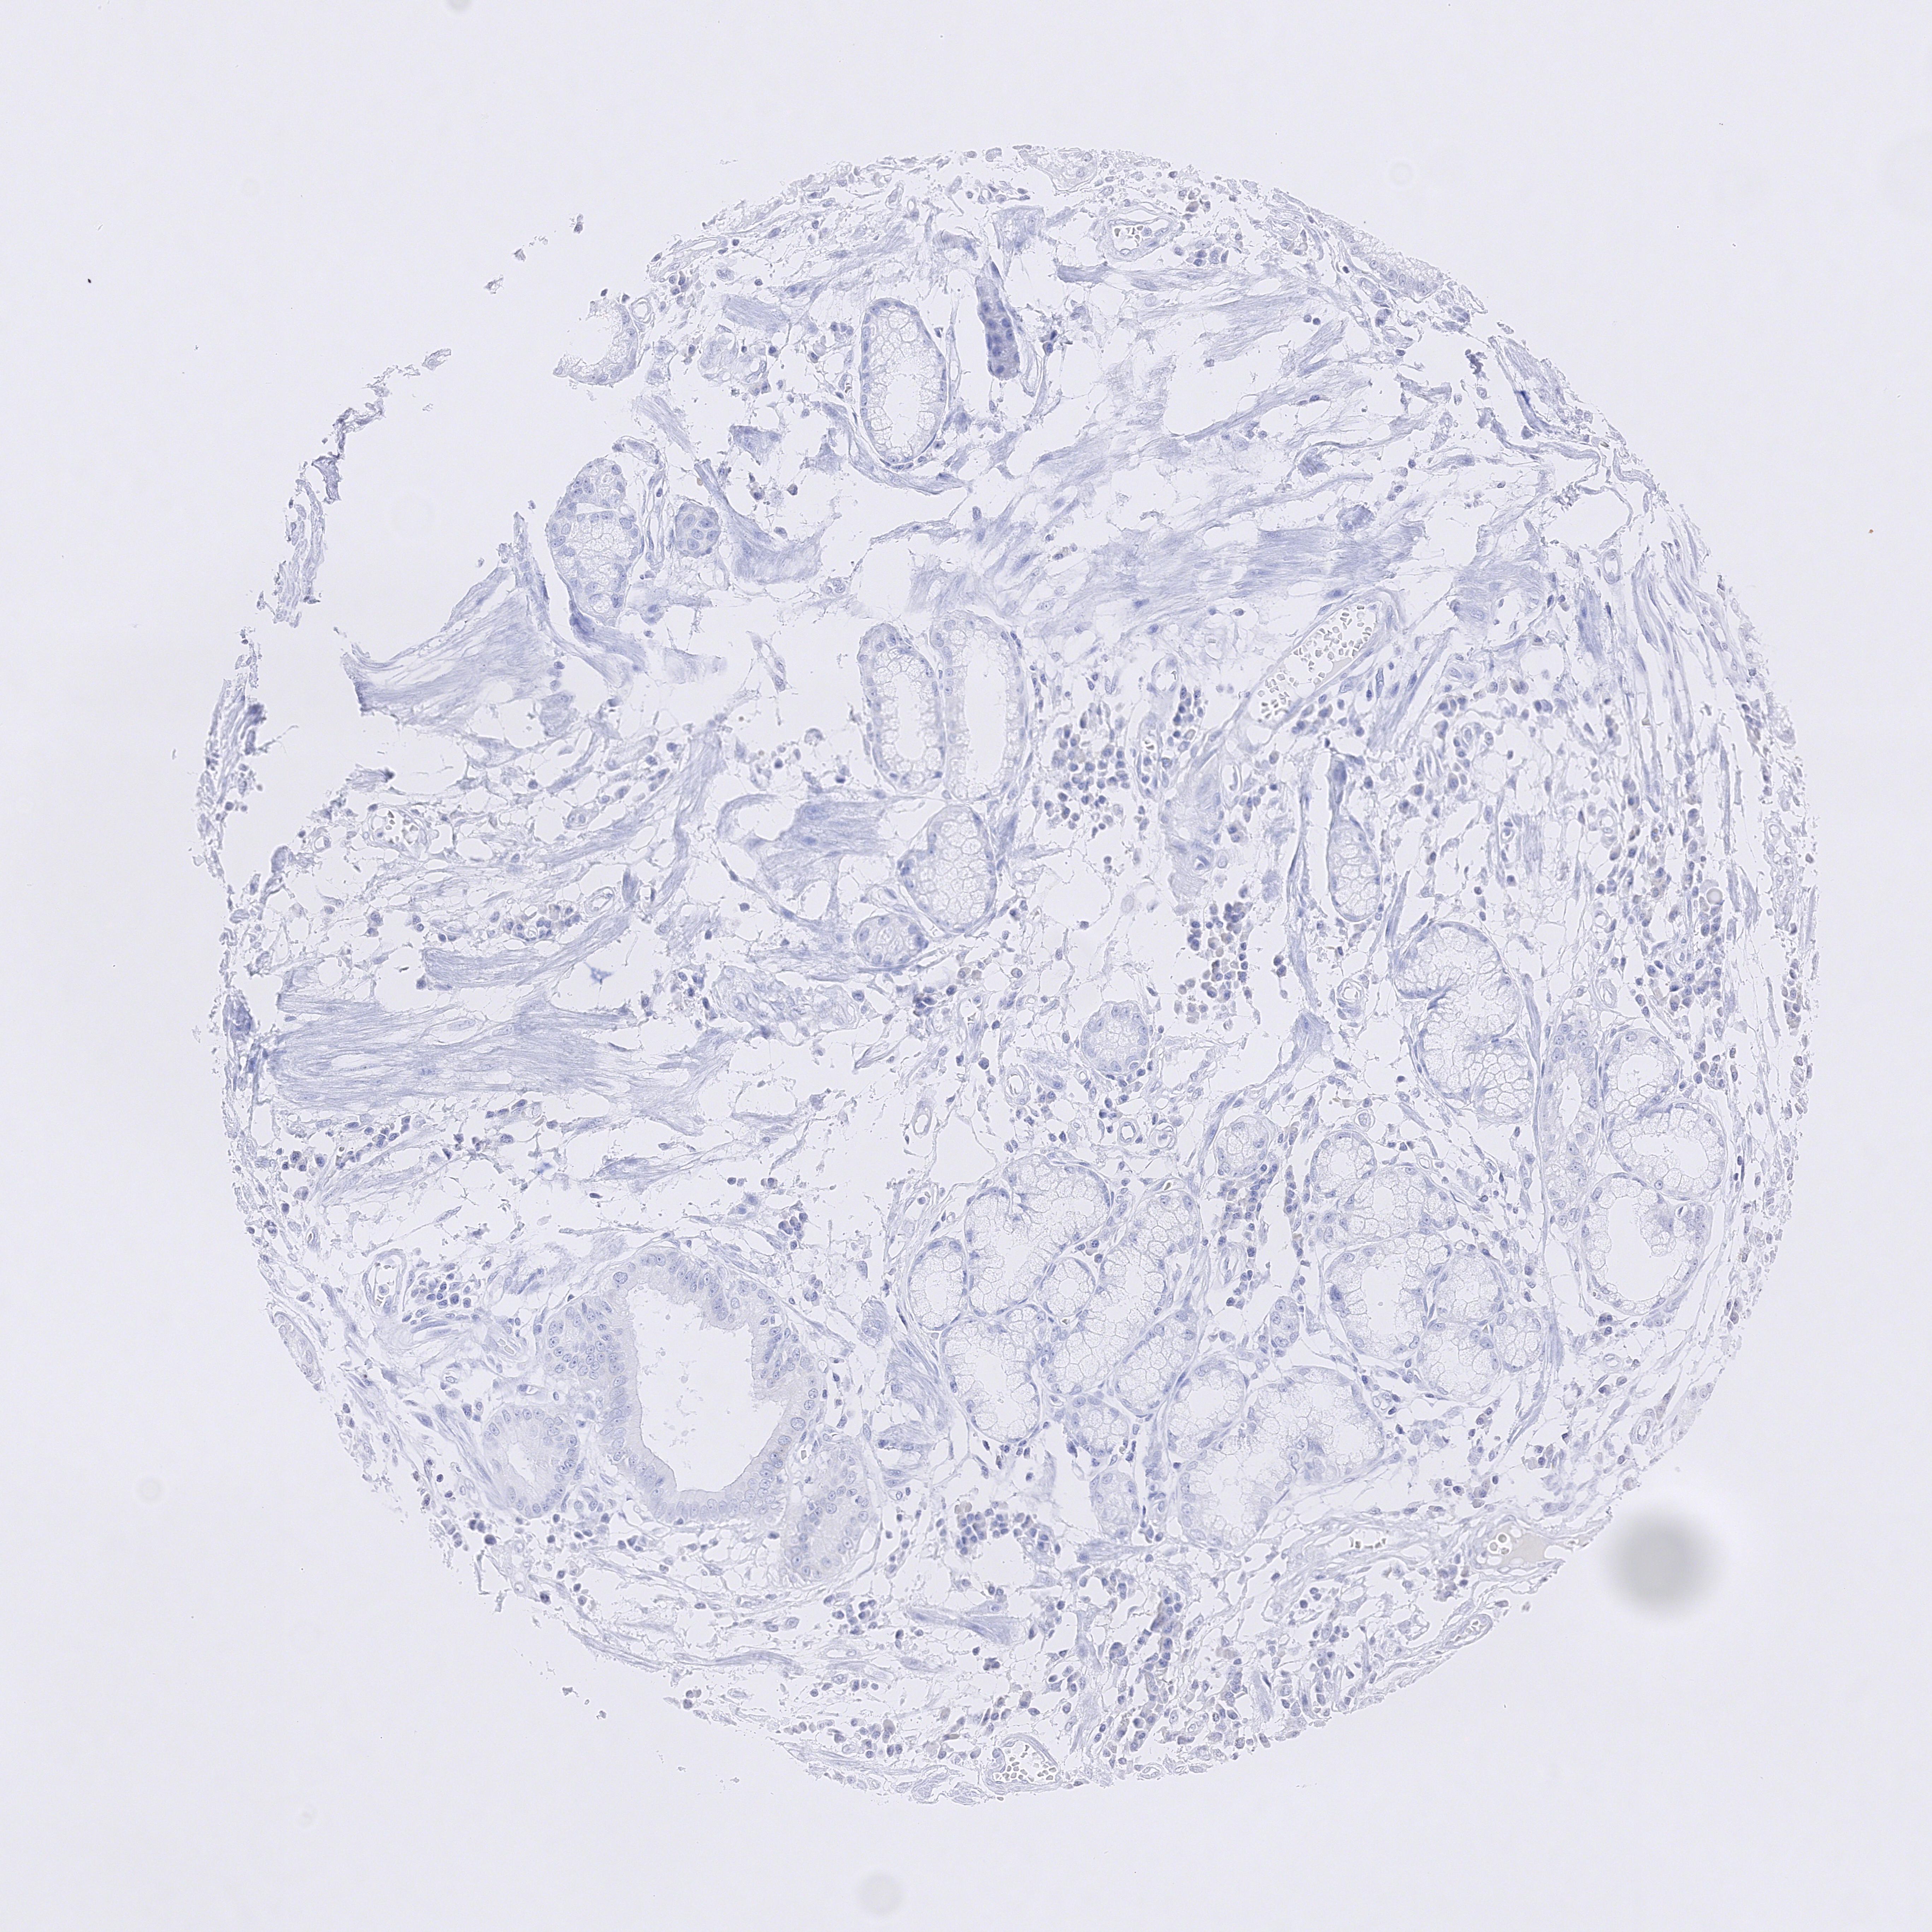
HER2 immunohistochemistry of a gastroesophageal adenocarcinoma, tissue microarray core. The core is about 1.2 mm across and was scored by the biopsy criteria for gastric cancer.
HER2 score: 0
Interpretation: negative